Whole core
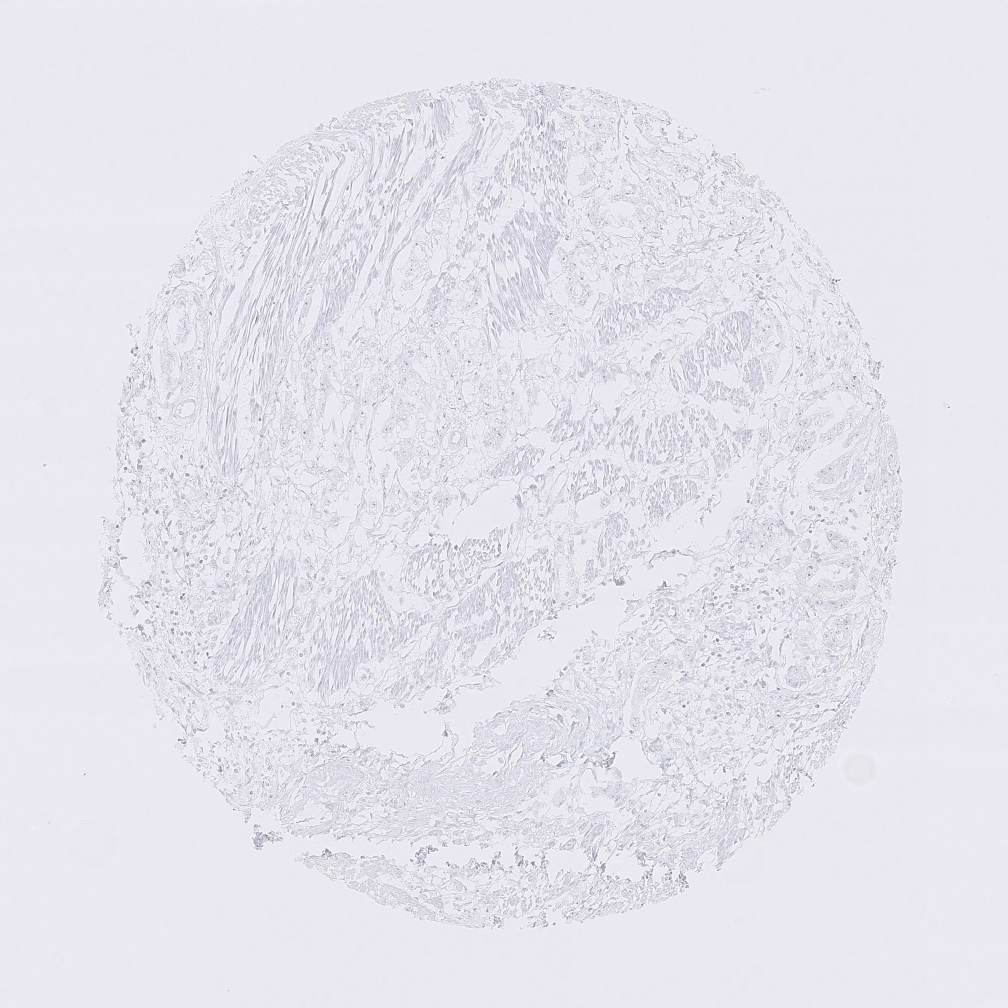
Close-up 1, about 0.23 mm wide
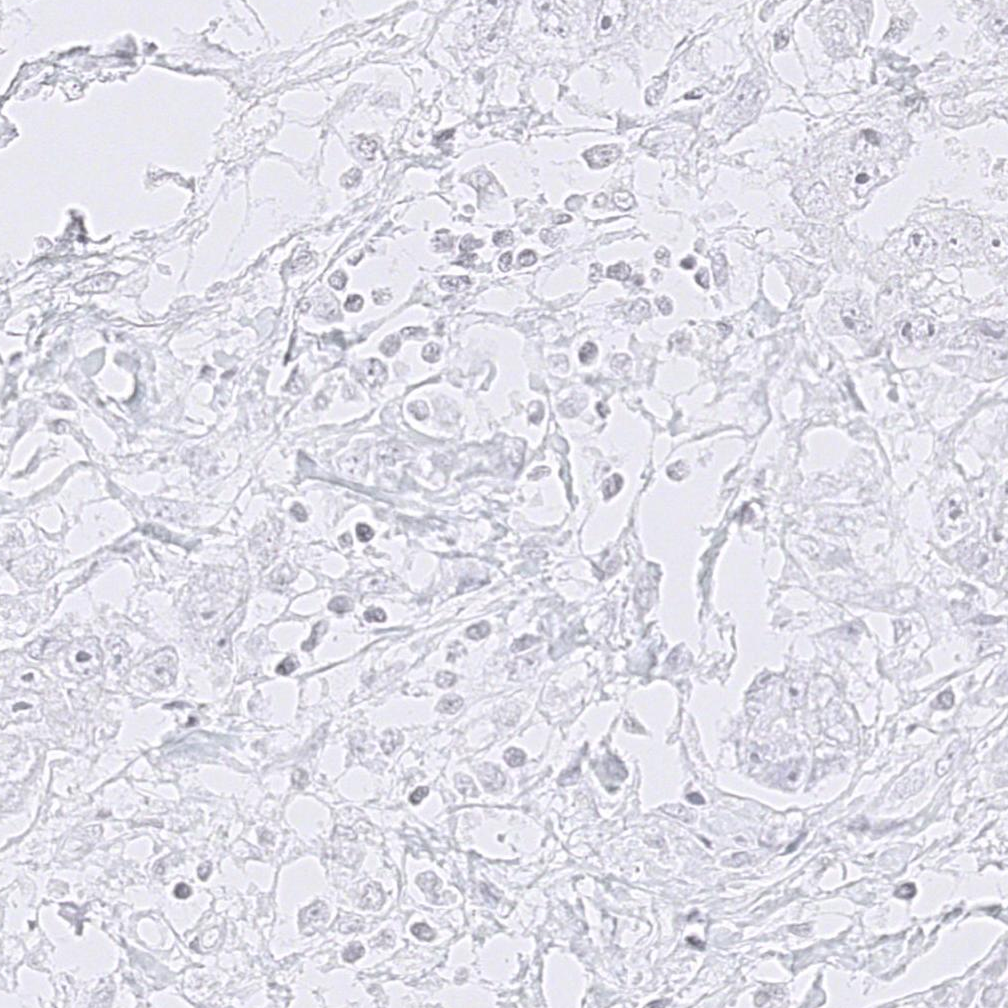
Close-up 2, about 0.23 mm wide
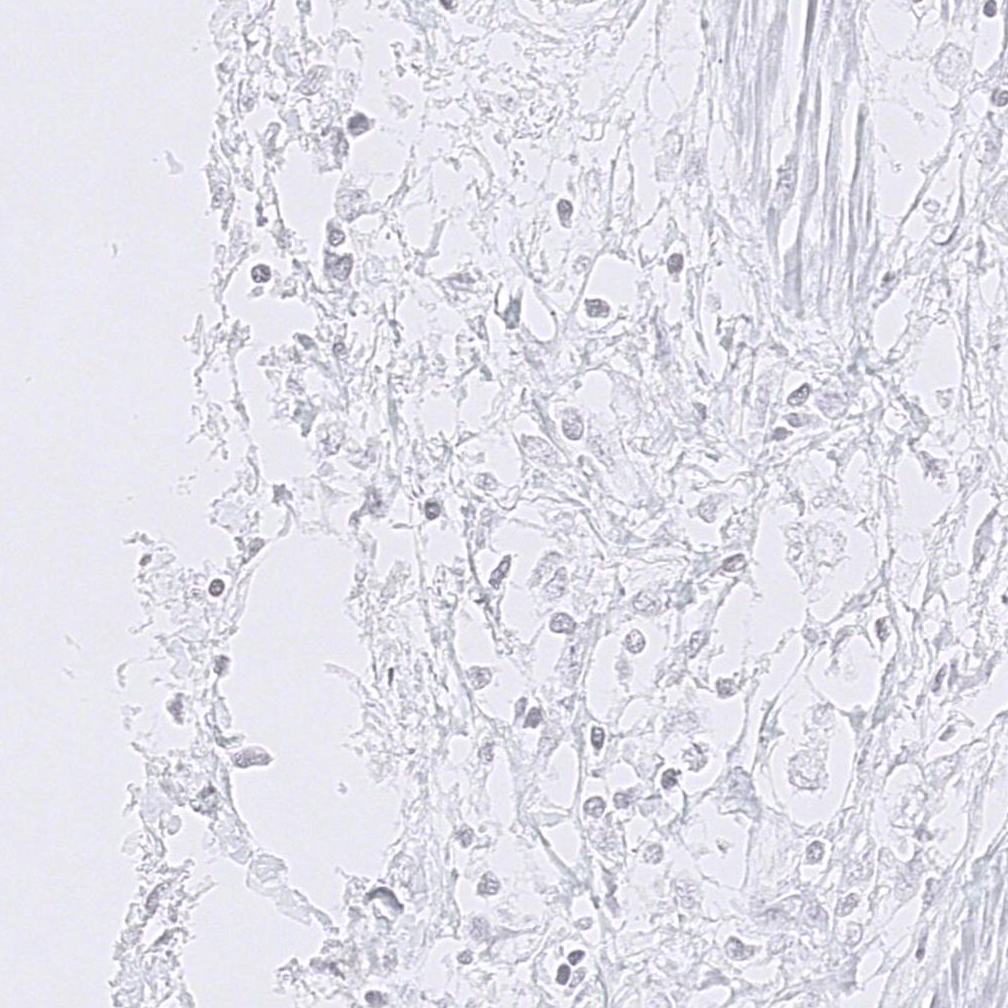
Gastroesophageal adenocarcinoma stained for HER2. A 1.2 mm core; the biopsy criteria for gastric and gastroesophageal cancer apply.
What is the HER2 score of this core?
Score 0, which is negative.